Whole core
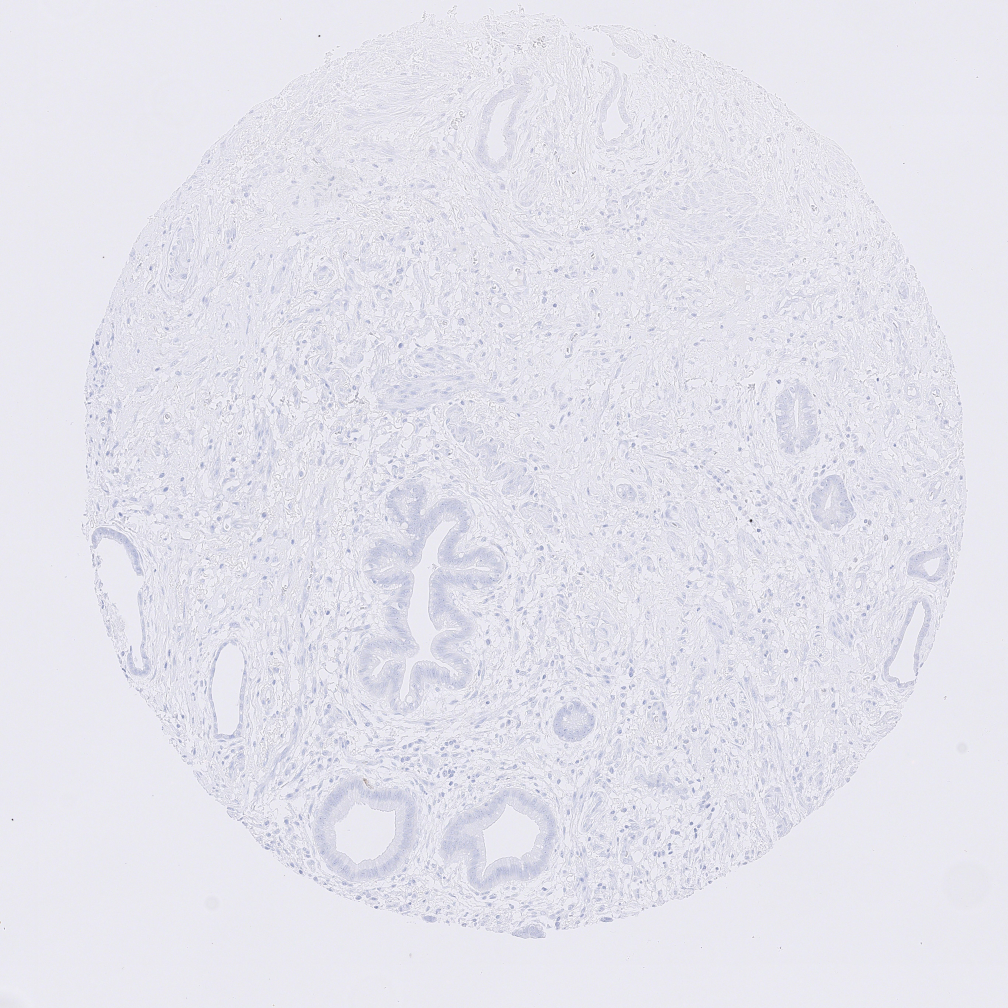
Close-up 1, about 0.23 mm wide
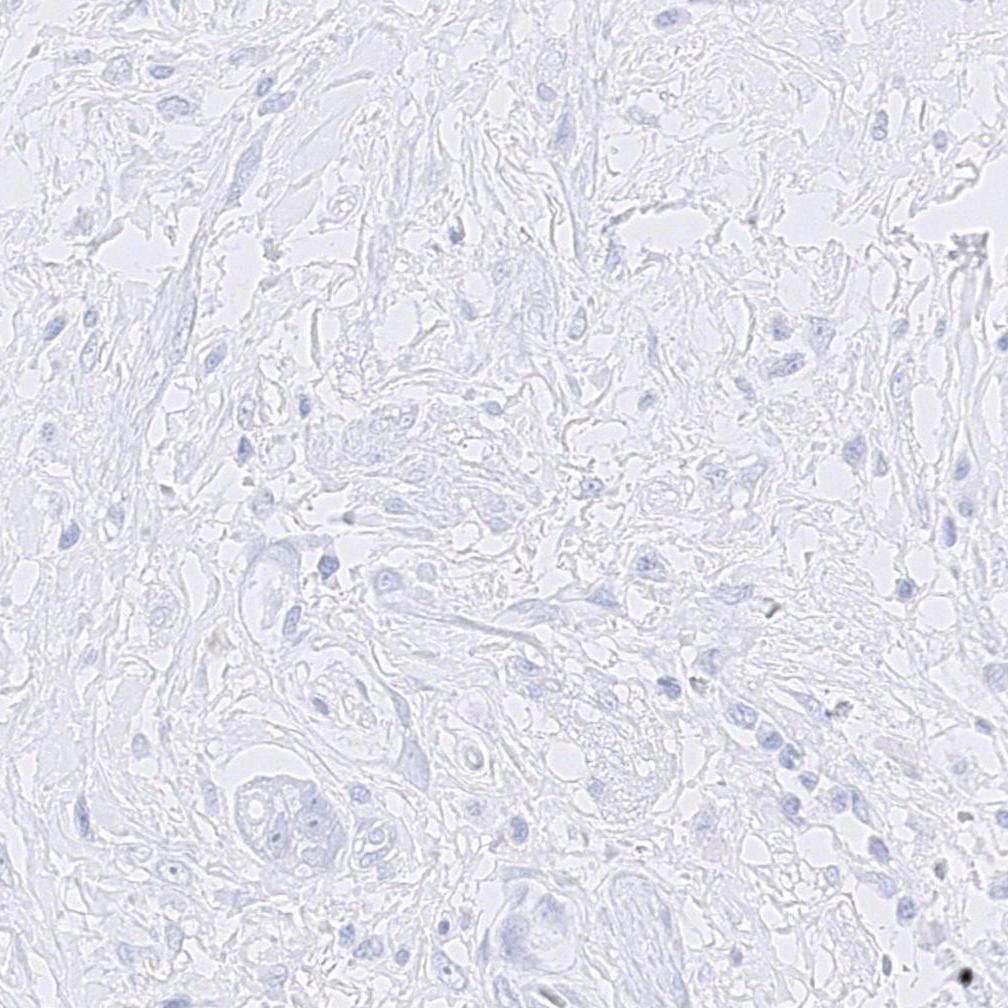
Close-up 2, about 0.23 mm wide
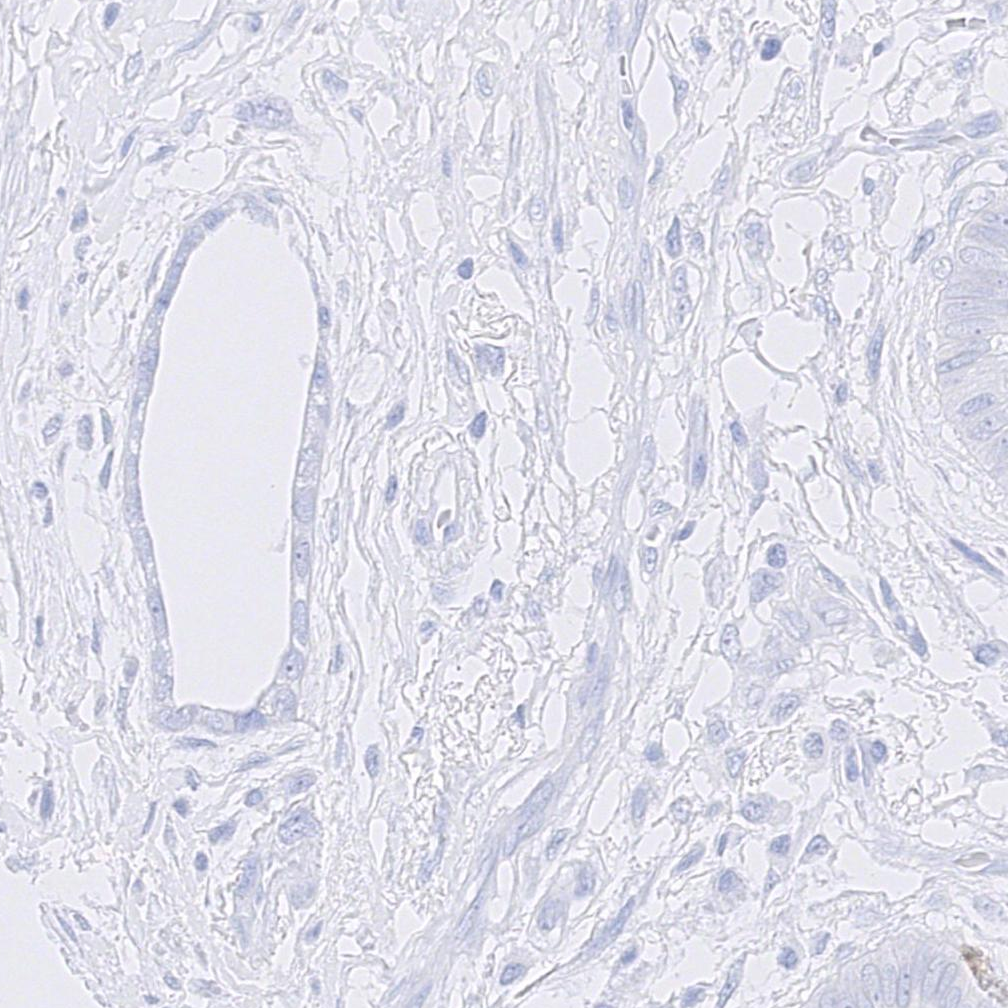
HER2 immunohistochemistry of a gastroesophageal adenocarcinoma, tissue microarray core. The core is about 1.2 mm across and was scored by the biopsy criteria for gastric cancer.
IHC score: 0
Interpretation: negative